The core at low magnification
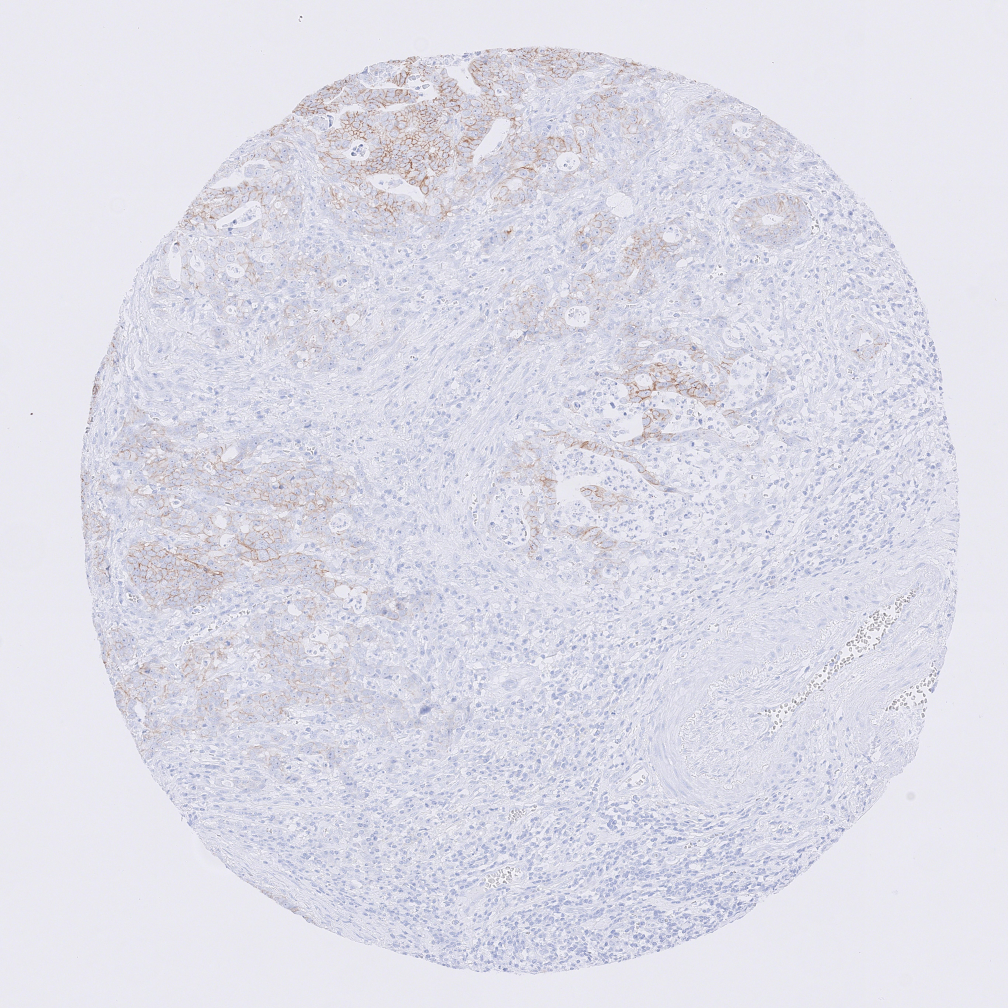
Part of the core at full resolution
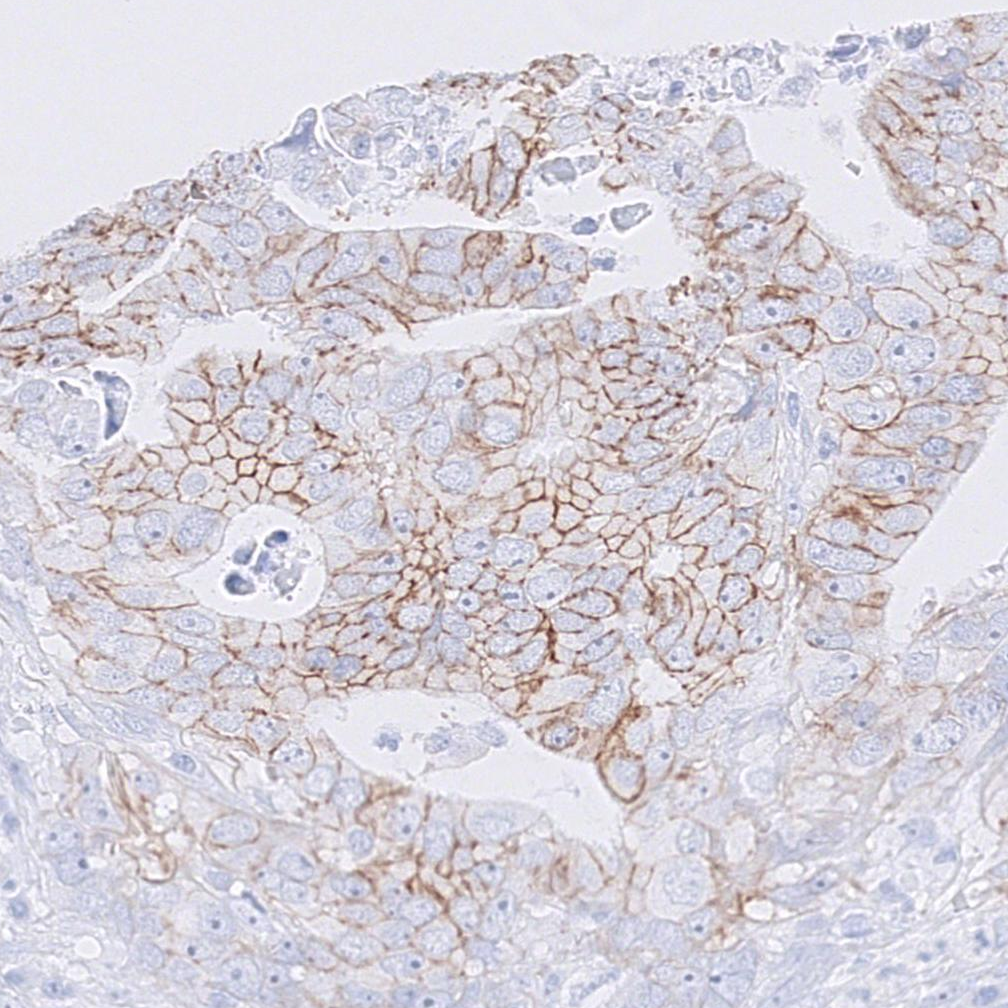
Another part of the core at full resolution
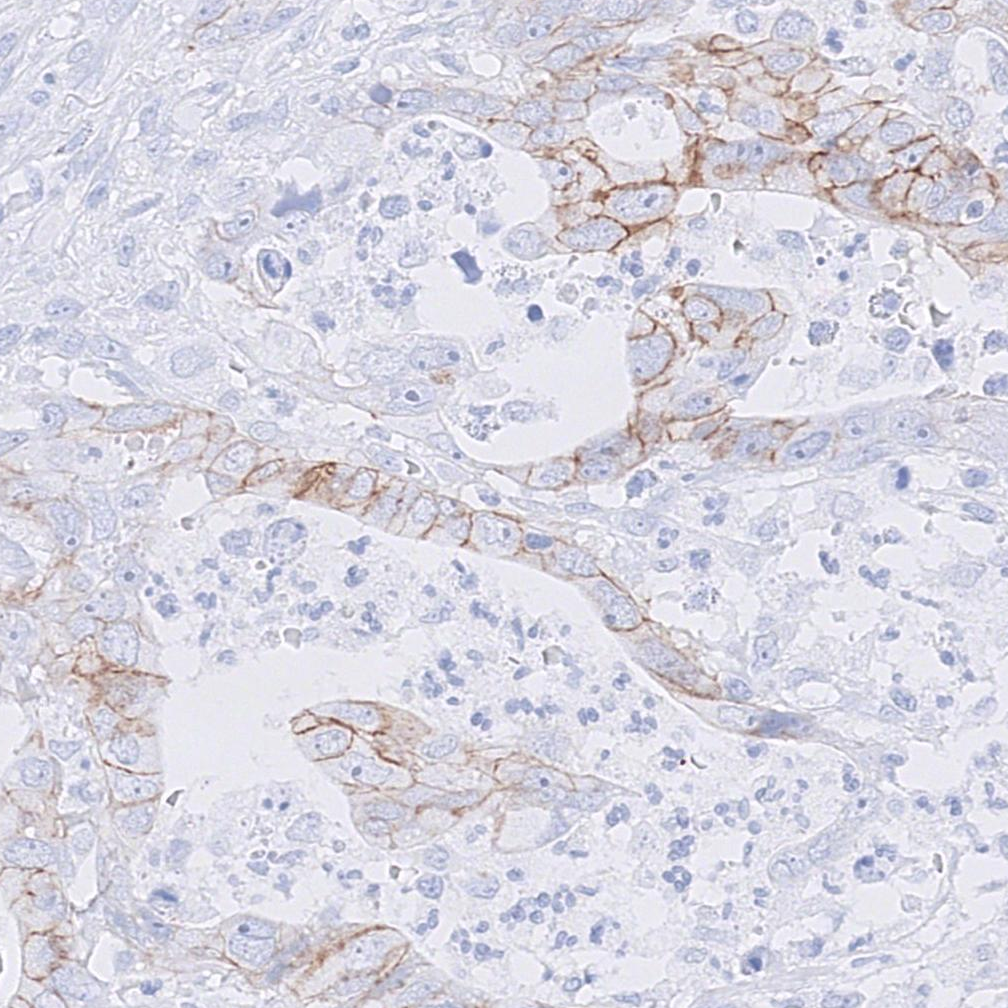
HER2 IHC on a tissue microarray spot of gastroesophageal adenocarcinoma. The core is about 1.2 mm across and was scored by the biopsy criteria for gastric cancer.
HER2 score 3+, positive.